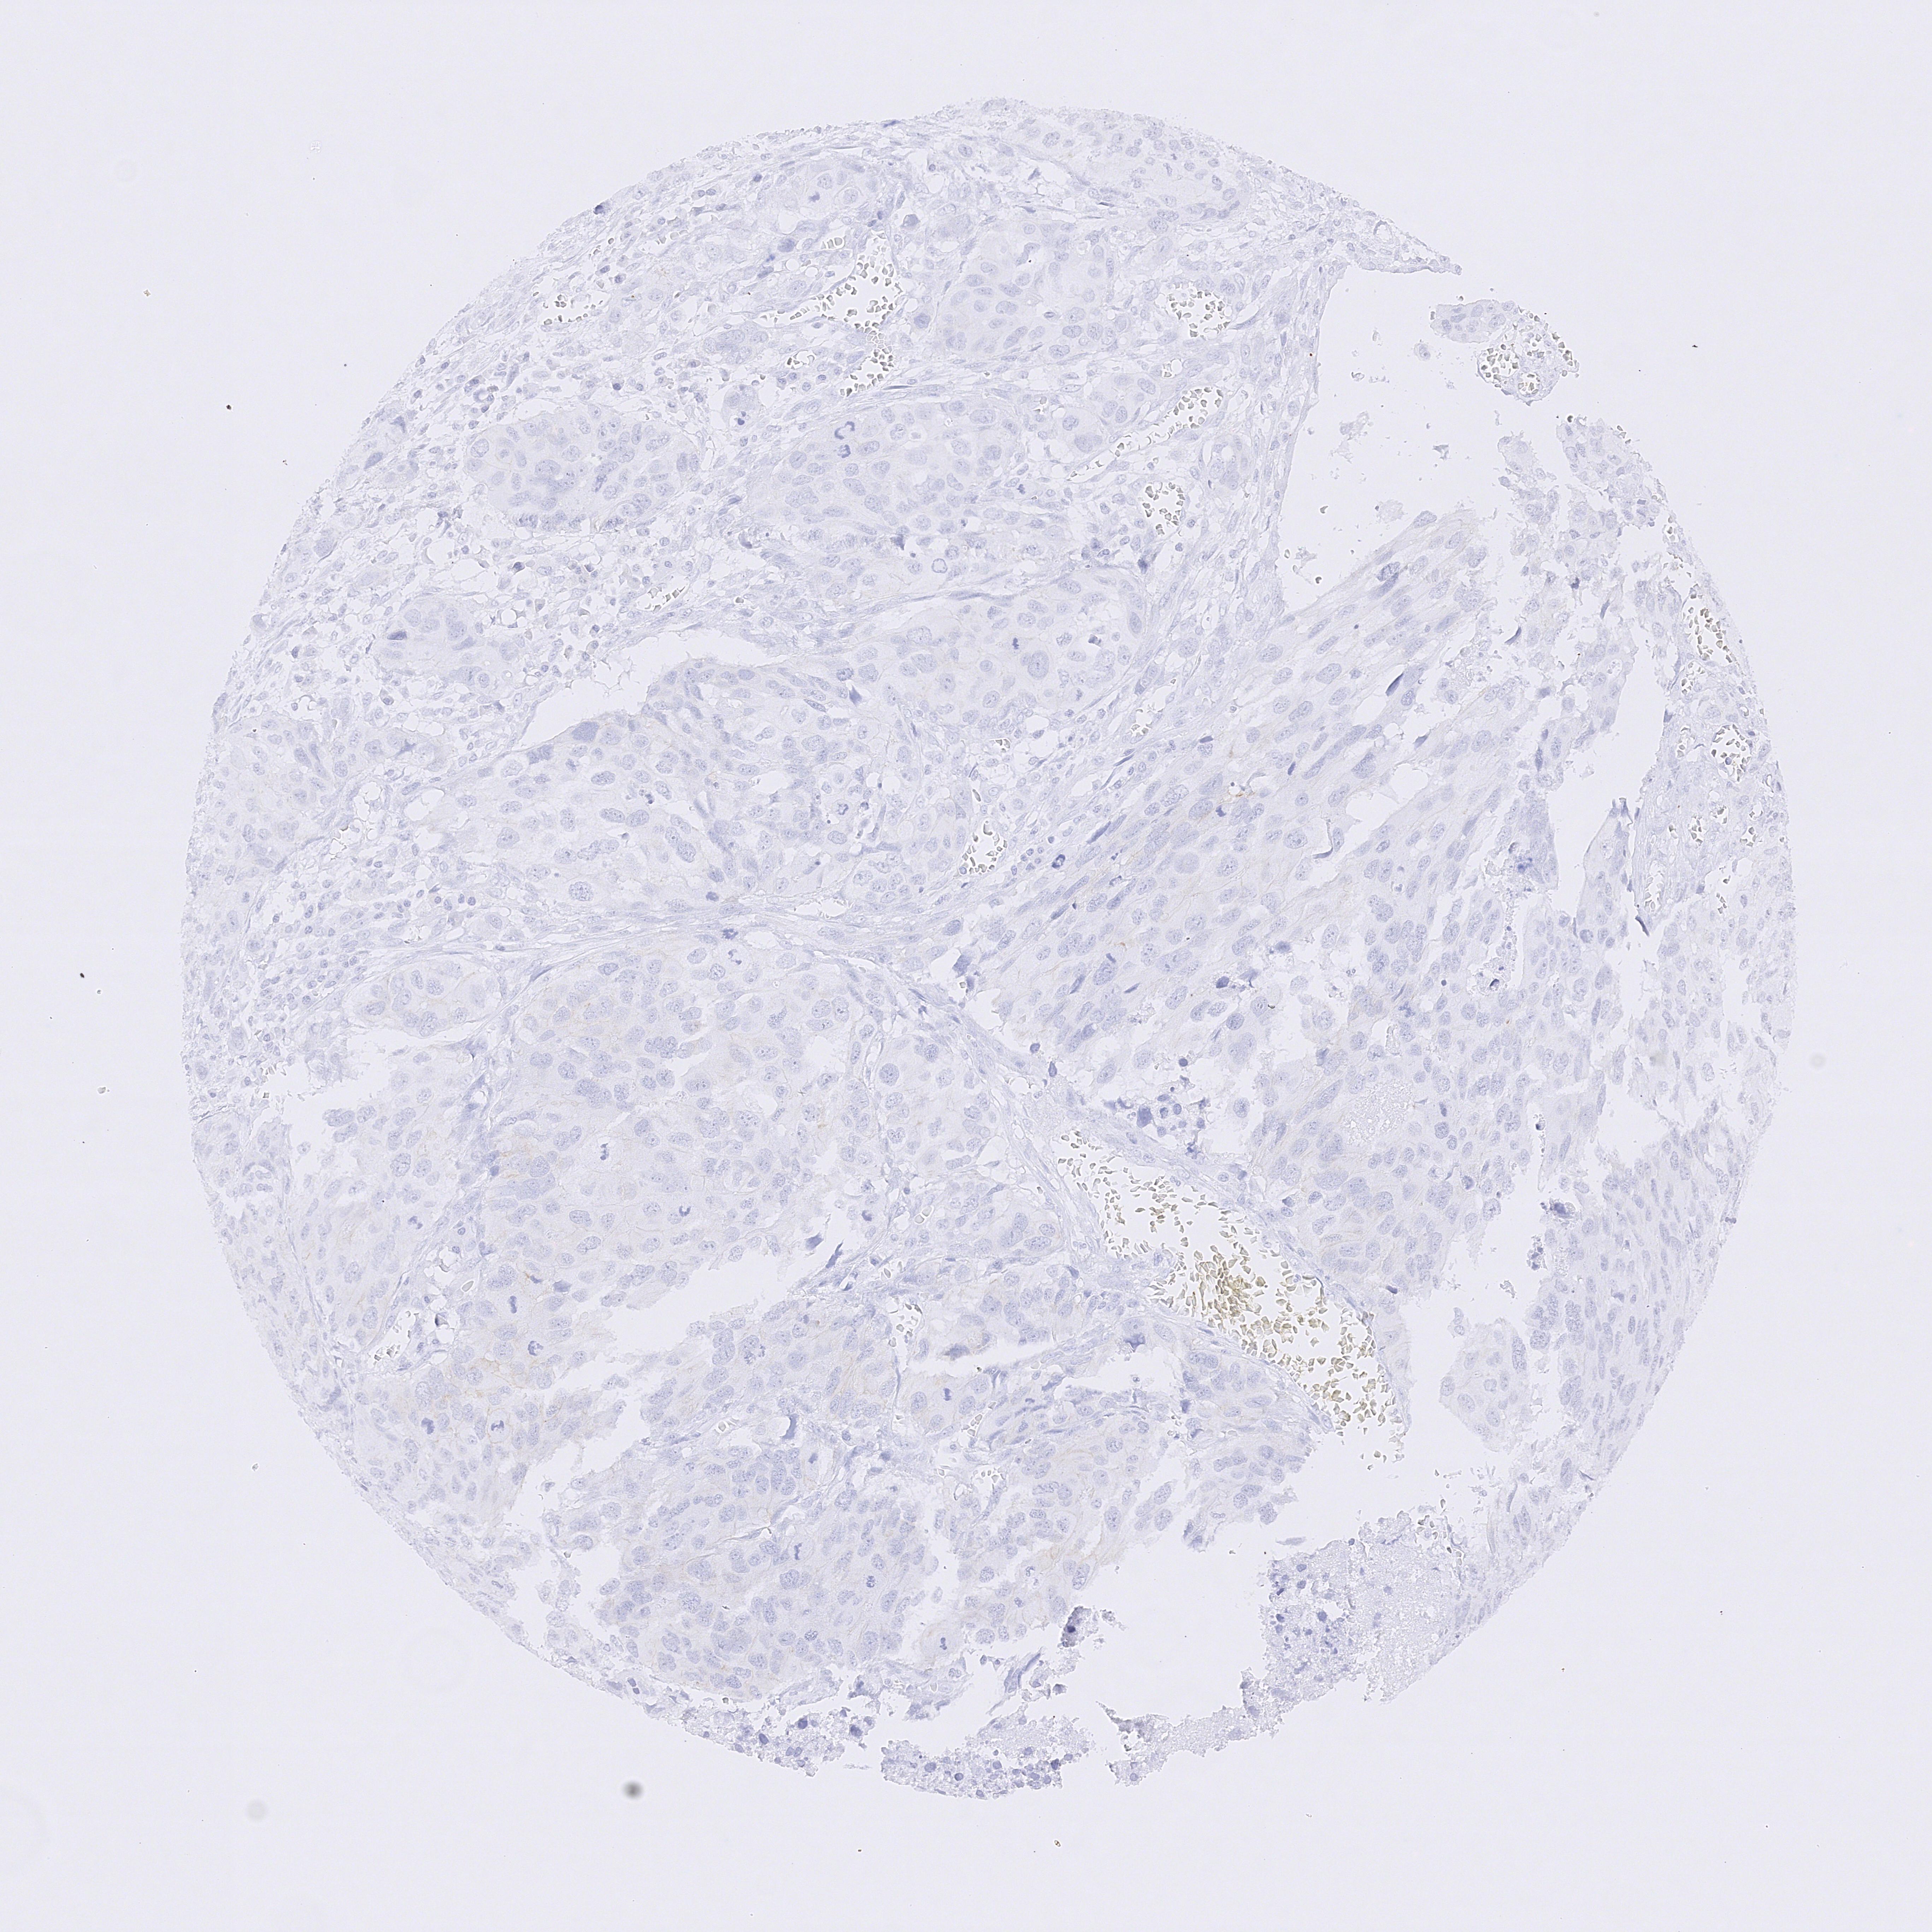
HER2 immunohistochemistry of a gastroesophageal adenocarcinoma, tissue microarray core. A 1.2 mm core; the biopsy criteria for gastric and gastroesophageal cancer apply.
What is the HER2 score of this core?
HER2 score: 0 (negative).